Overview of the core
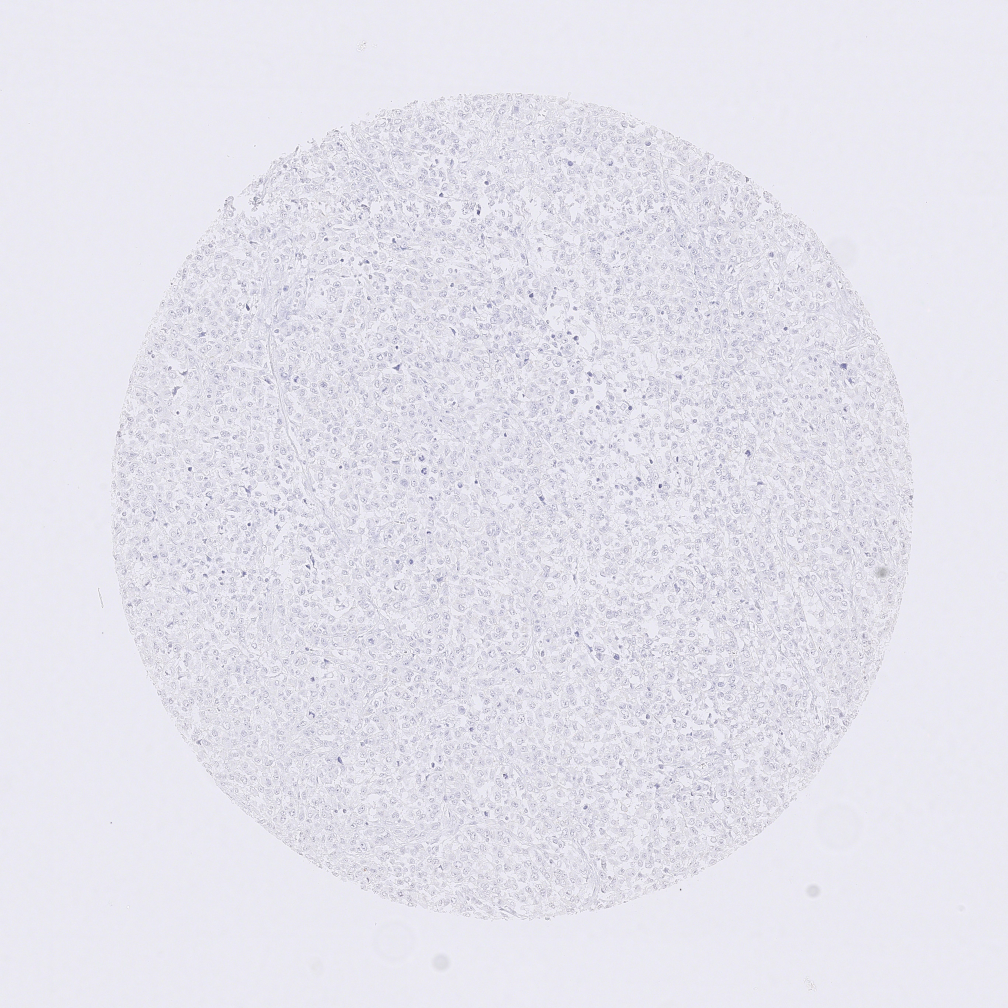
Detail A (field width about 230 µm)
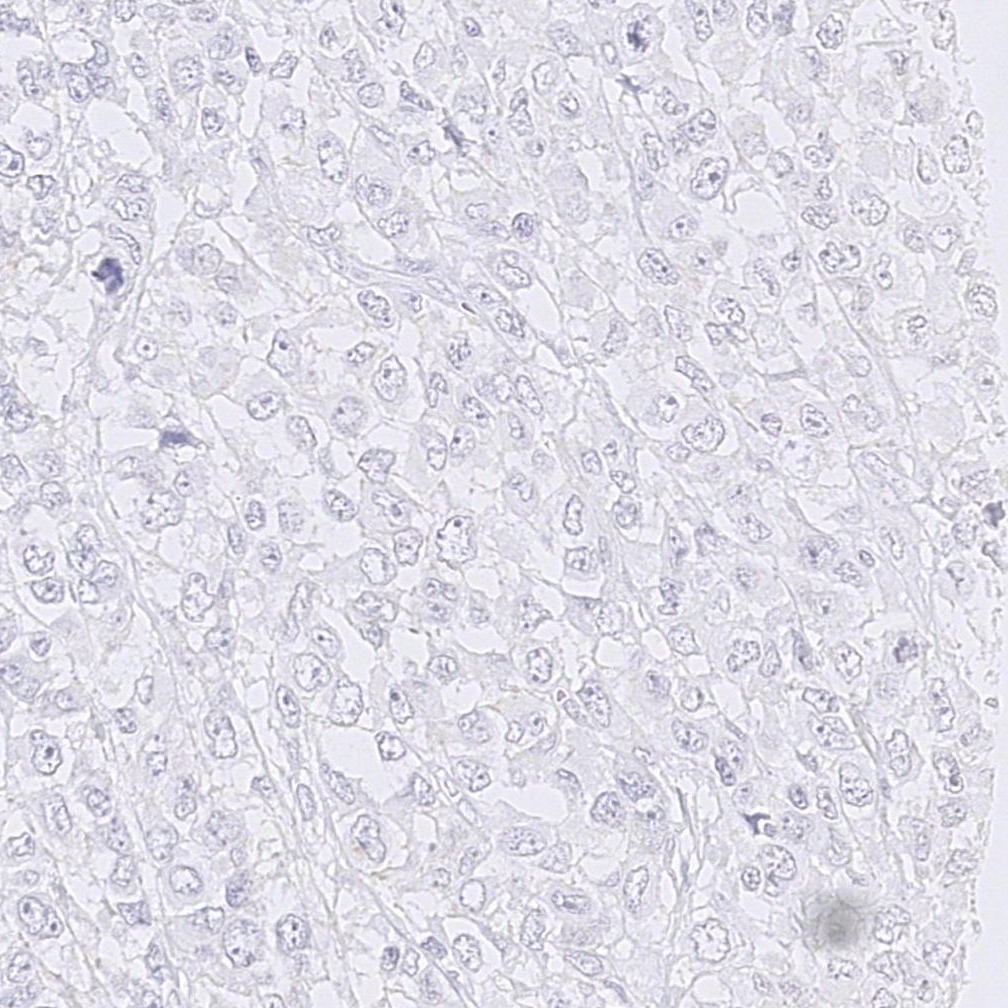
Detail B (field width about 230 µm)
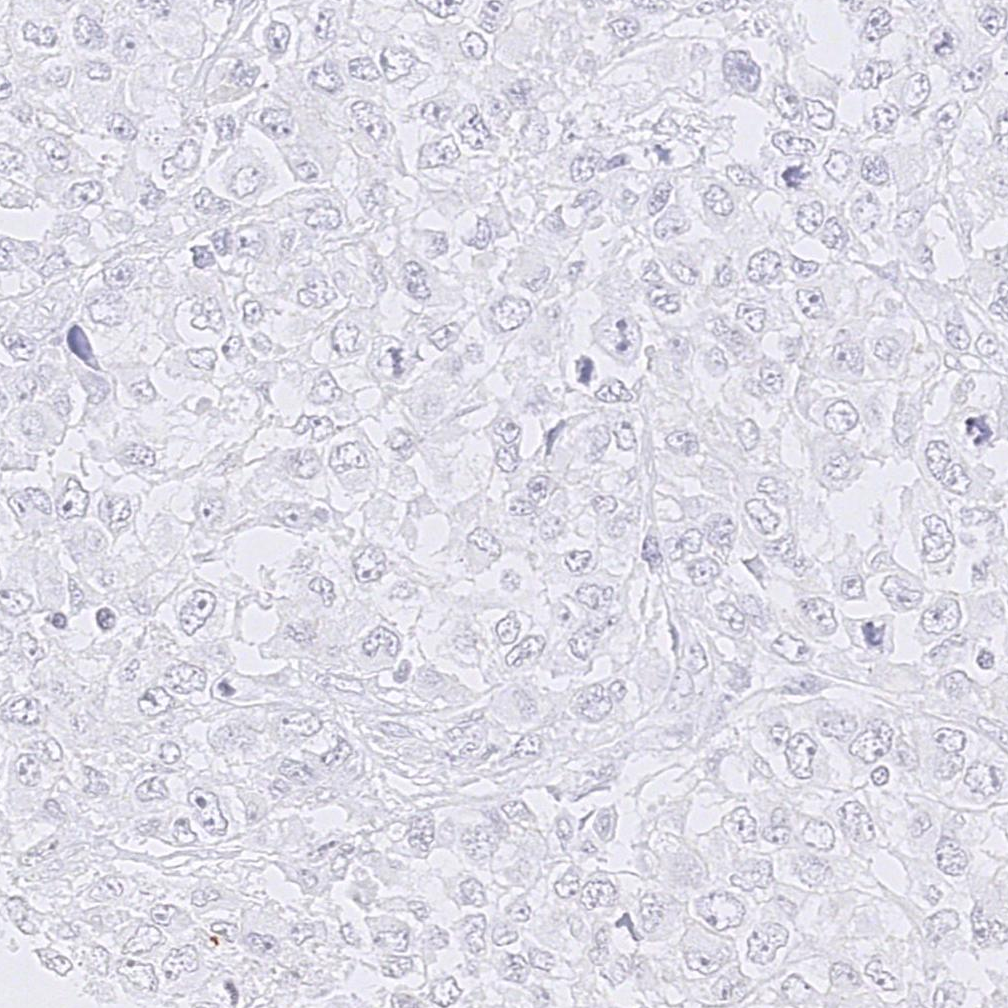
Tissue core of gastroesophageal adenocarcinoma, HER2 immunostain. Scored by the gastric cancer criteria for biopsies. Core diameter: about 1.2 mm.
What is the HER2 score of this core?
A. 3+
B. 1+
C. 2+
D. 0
D. 0